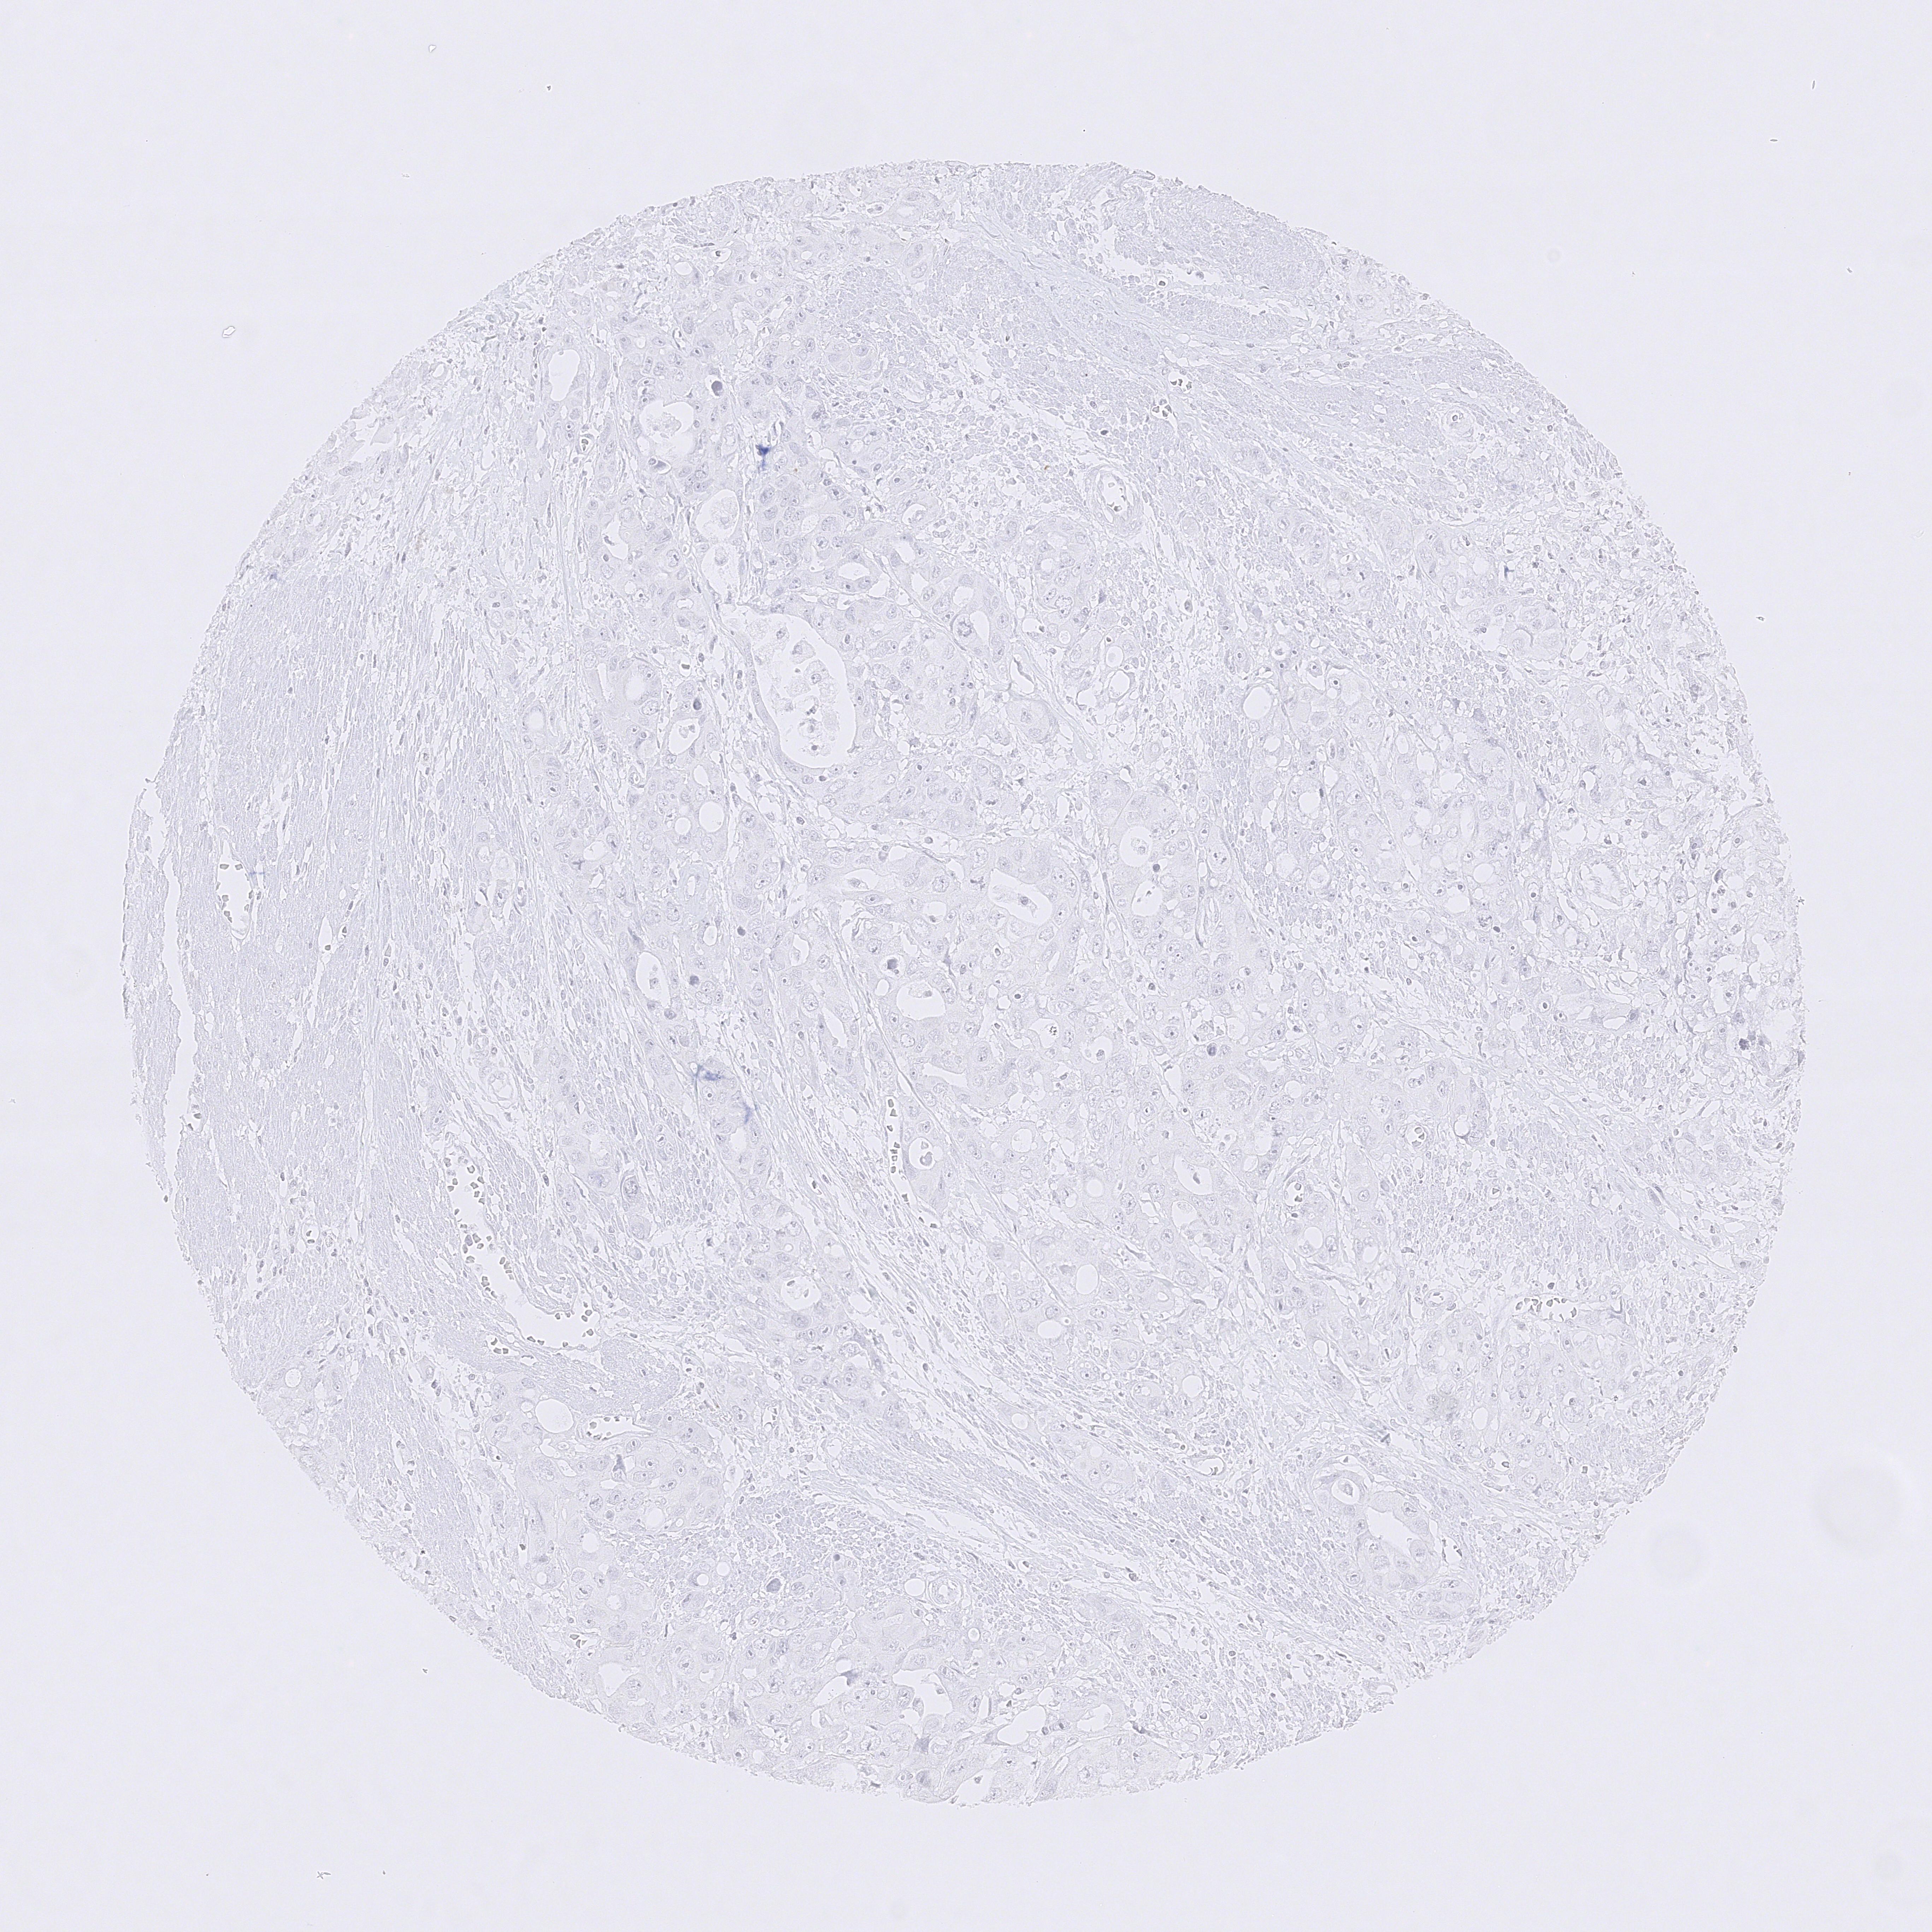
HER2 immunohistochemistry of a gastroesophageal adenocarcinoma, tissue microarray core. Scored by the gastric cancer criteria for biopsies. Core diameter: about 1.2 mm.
HER2 IHC score: 0 (negative).